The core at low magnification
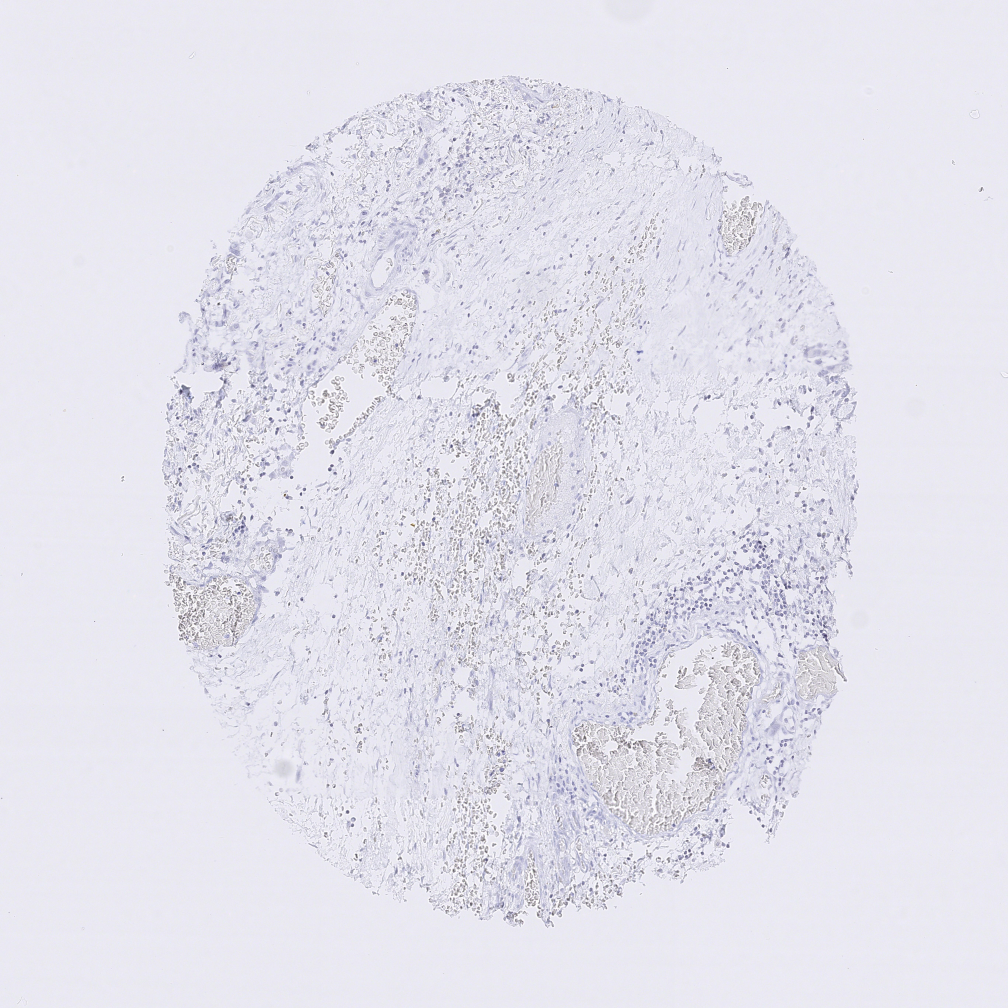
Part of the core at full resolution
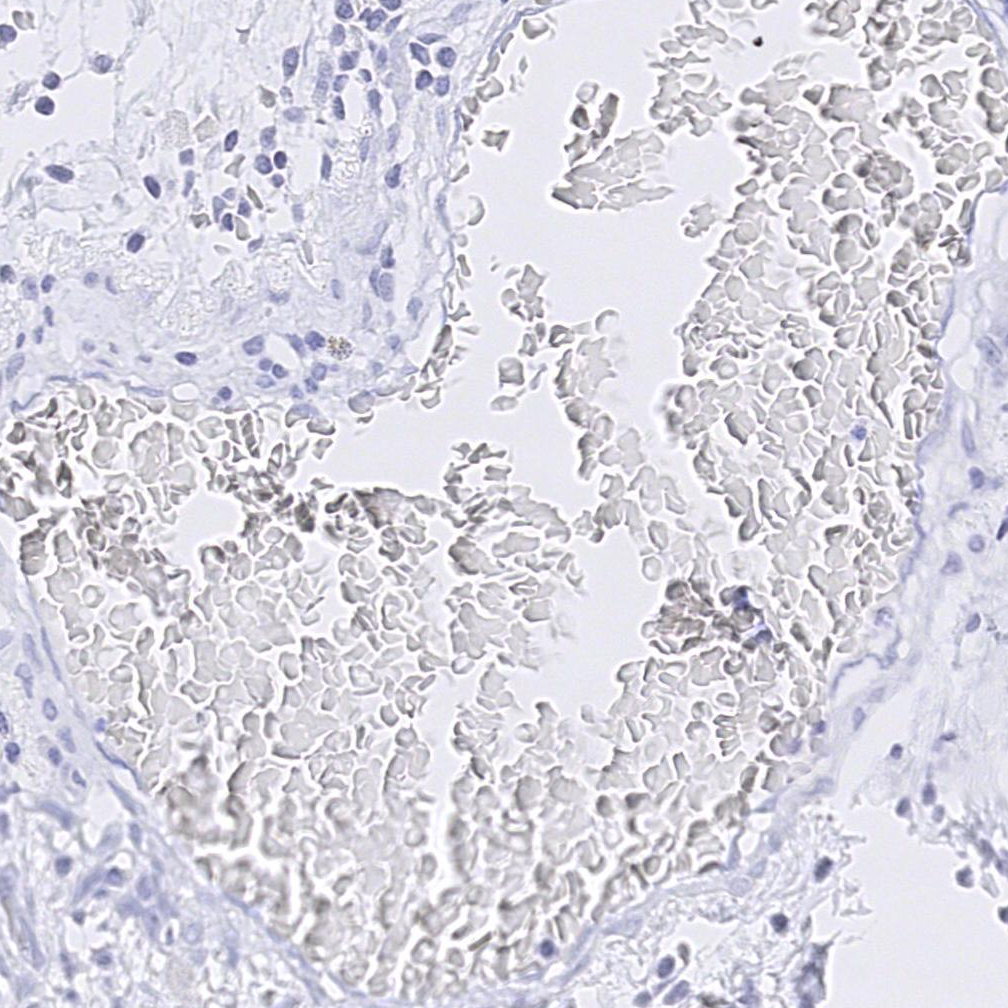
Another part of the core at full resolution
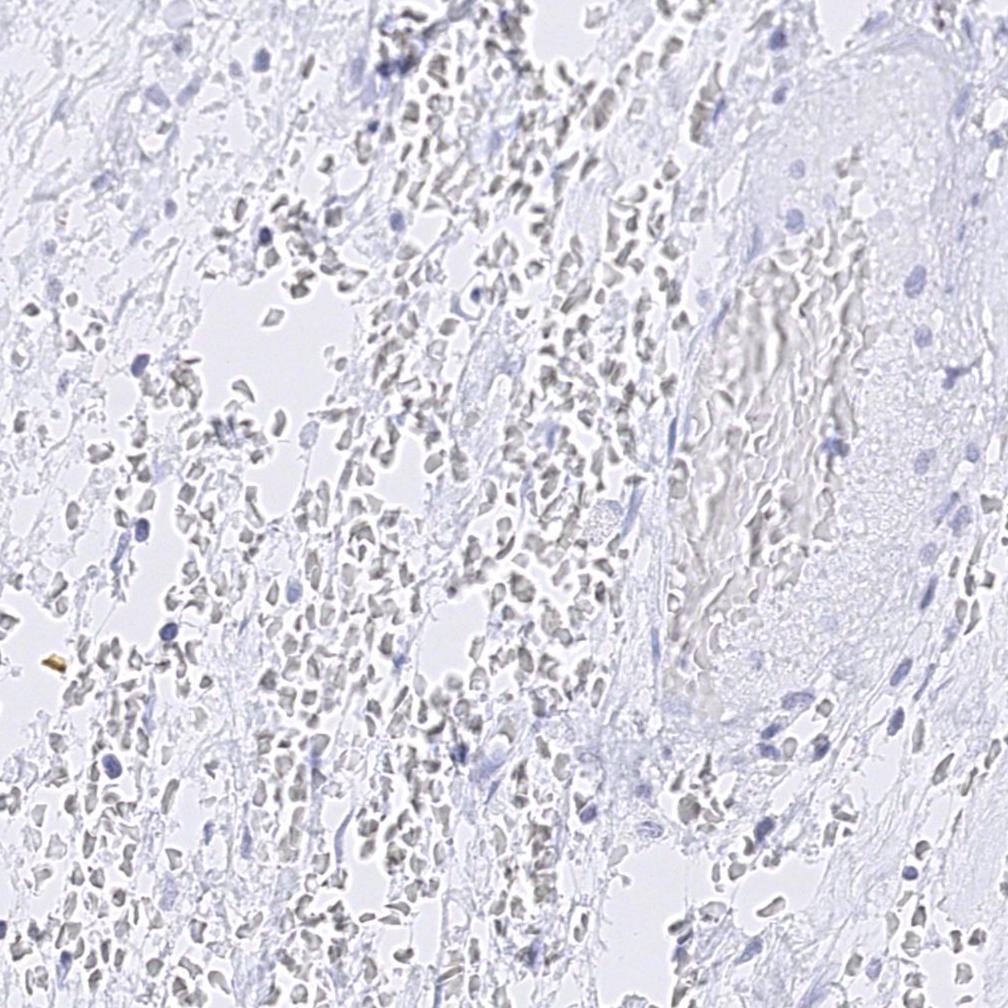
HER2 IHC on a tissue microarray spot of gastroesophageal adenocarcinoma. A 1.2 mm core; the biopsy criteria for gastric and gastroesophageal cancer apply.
HER2 IHC score: 0
Interpretation: negative